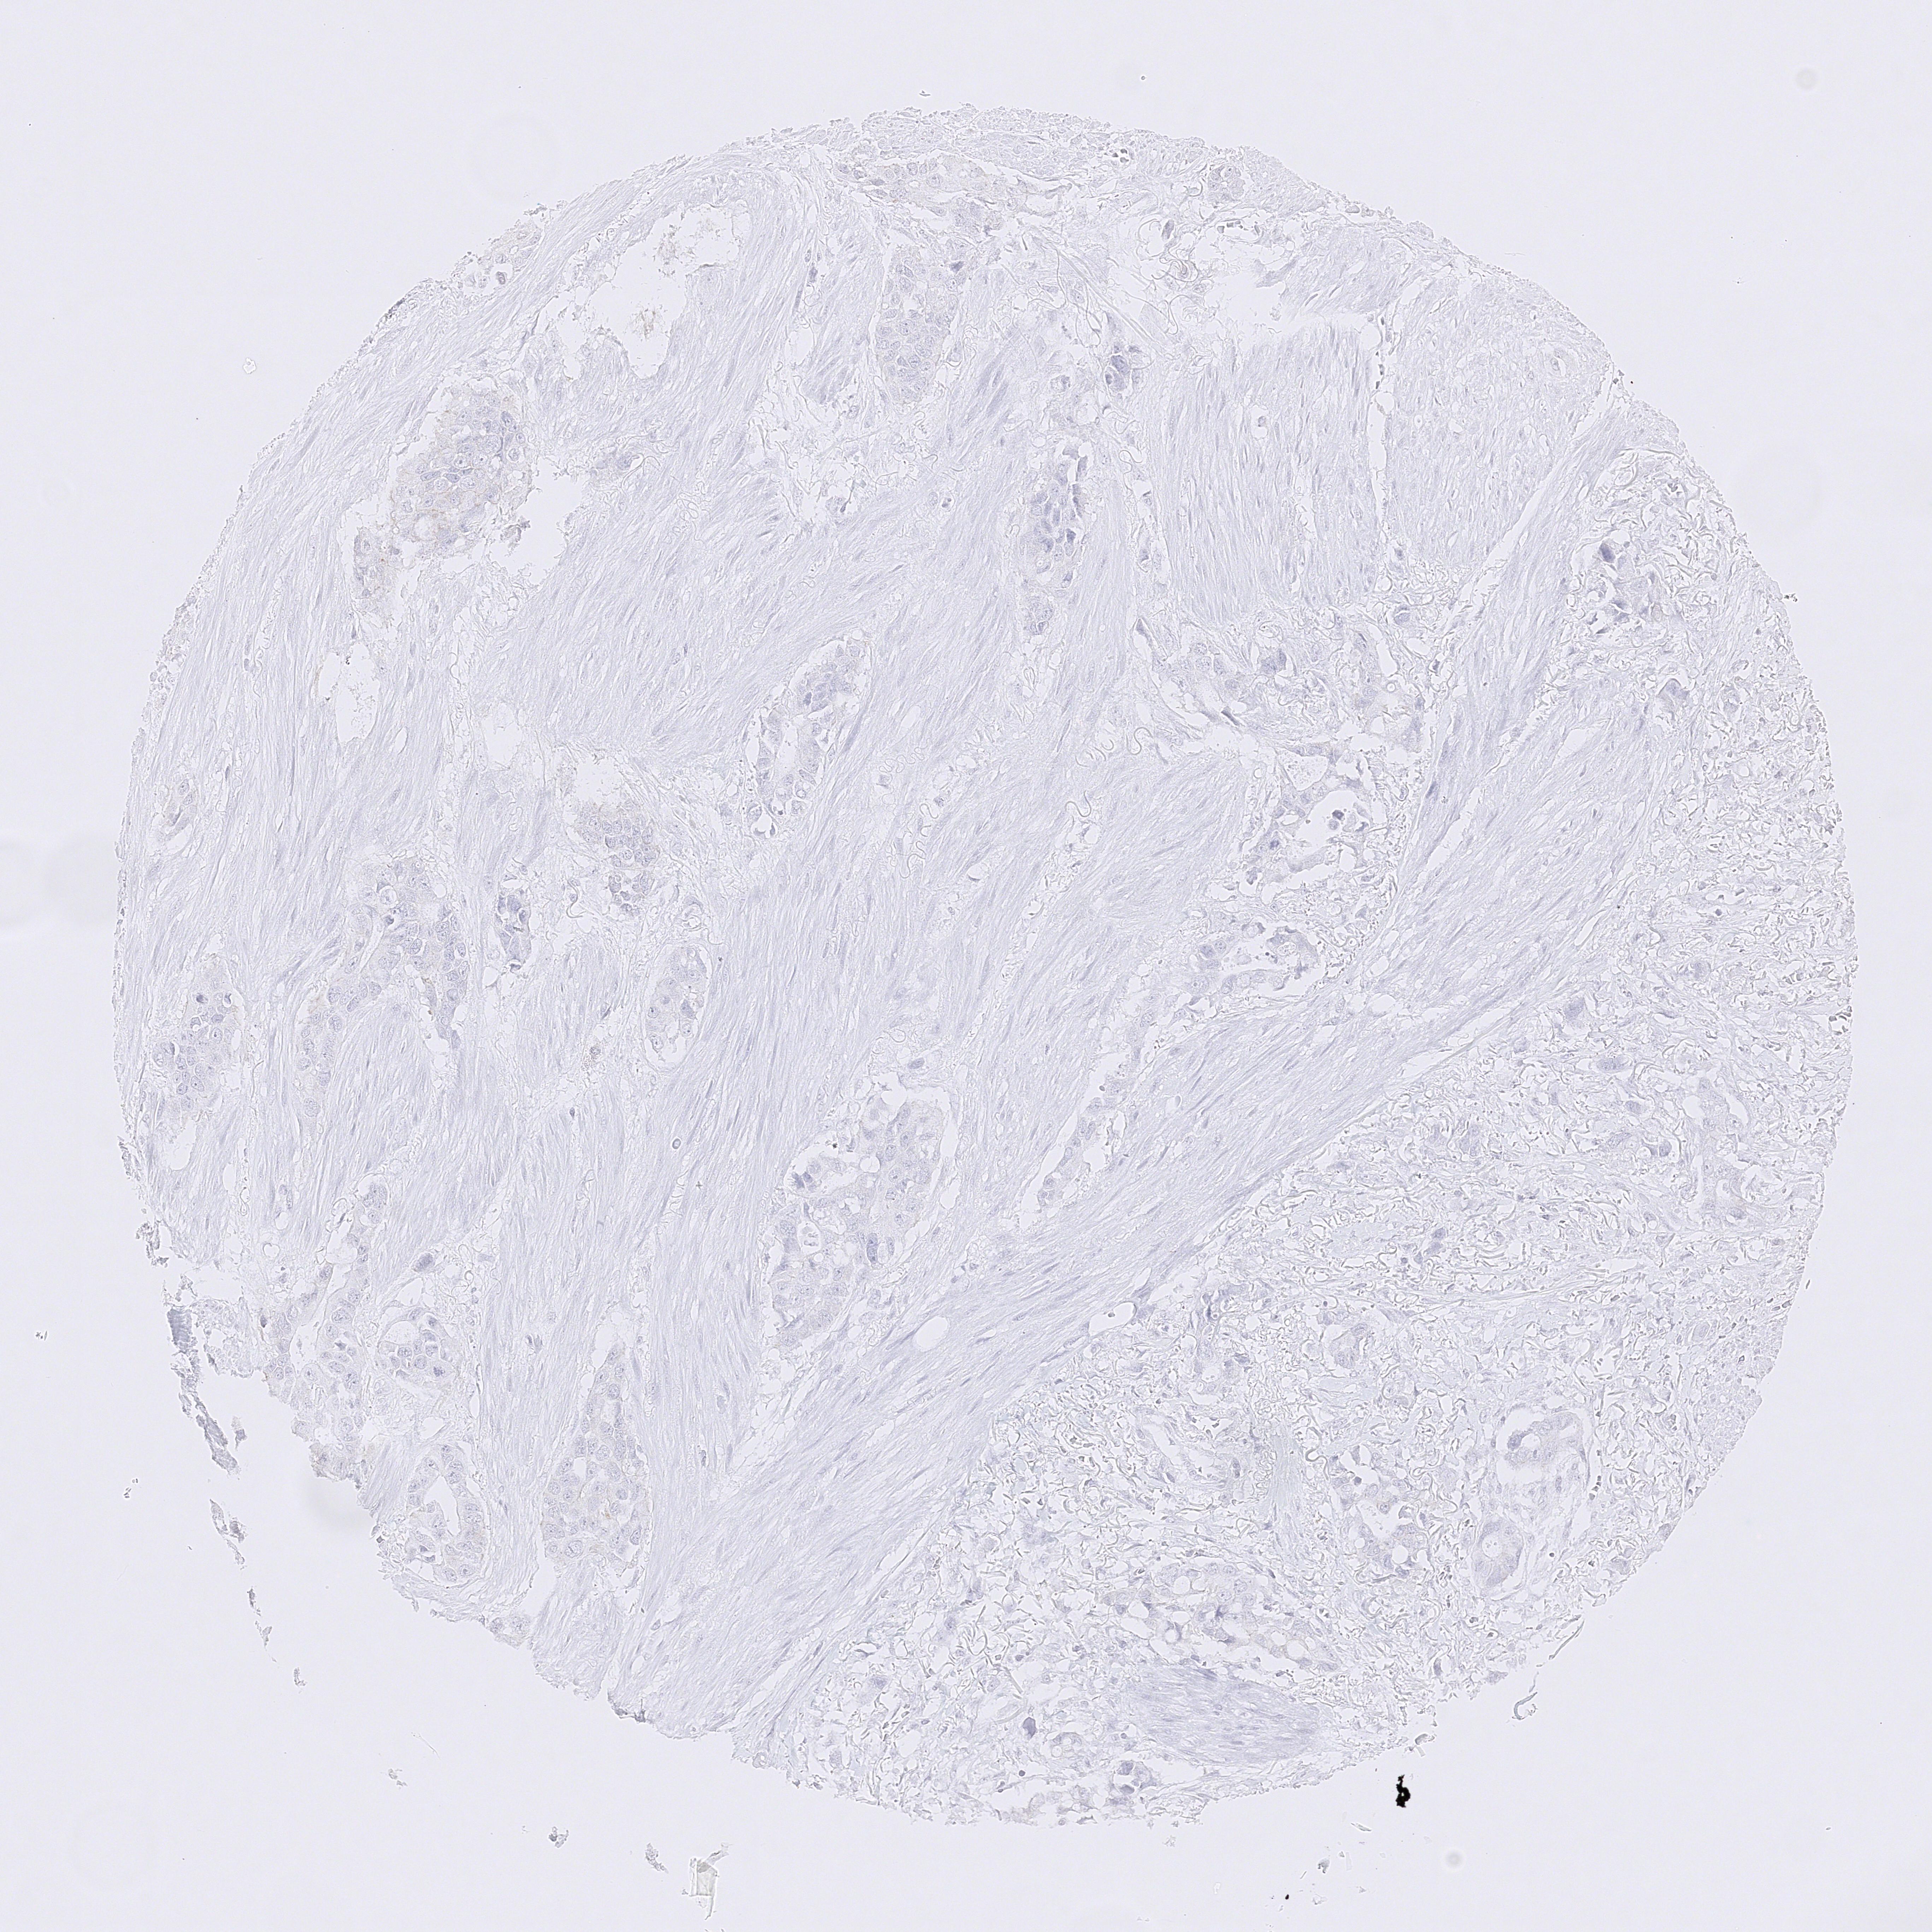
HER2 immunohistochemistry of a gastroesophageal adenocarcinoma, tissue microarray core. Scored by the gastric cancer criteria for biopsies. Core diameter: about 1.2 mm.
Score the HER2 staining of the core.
HER2 score 0, negative.